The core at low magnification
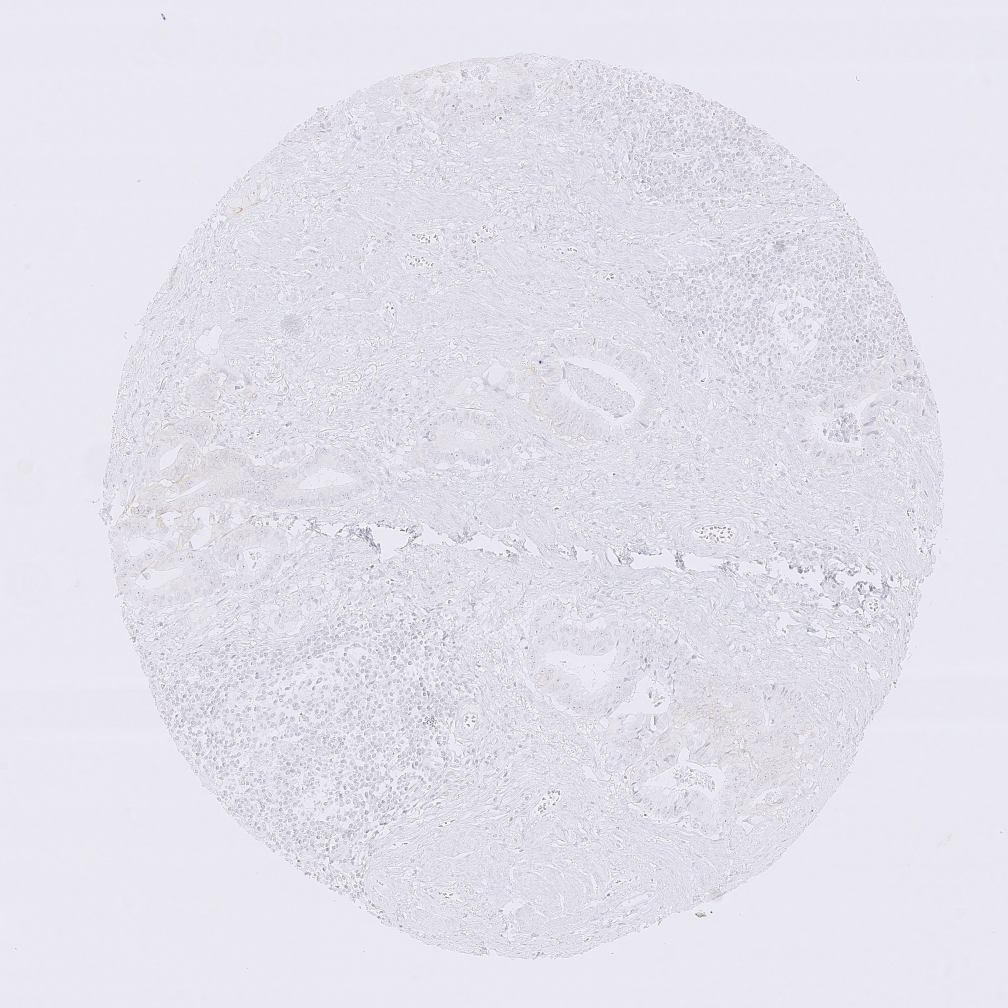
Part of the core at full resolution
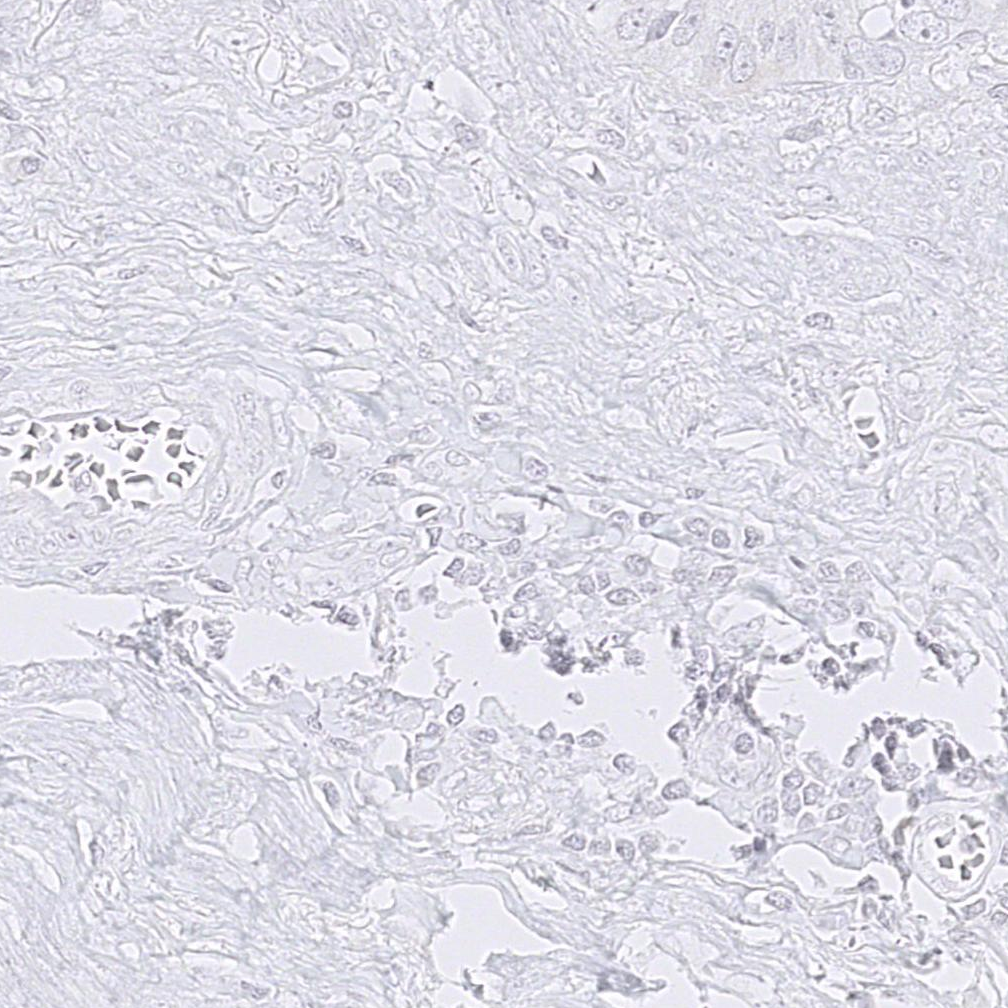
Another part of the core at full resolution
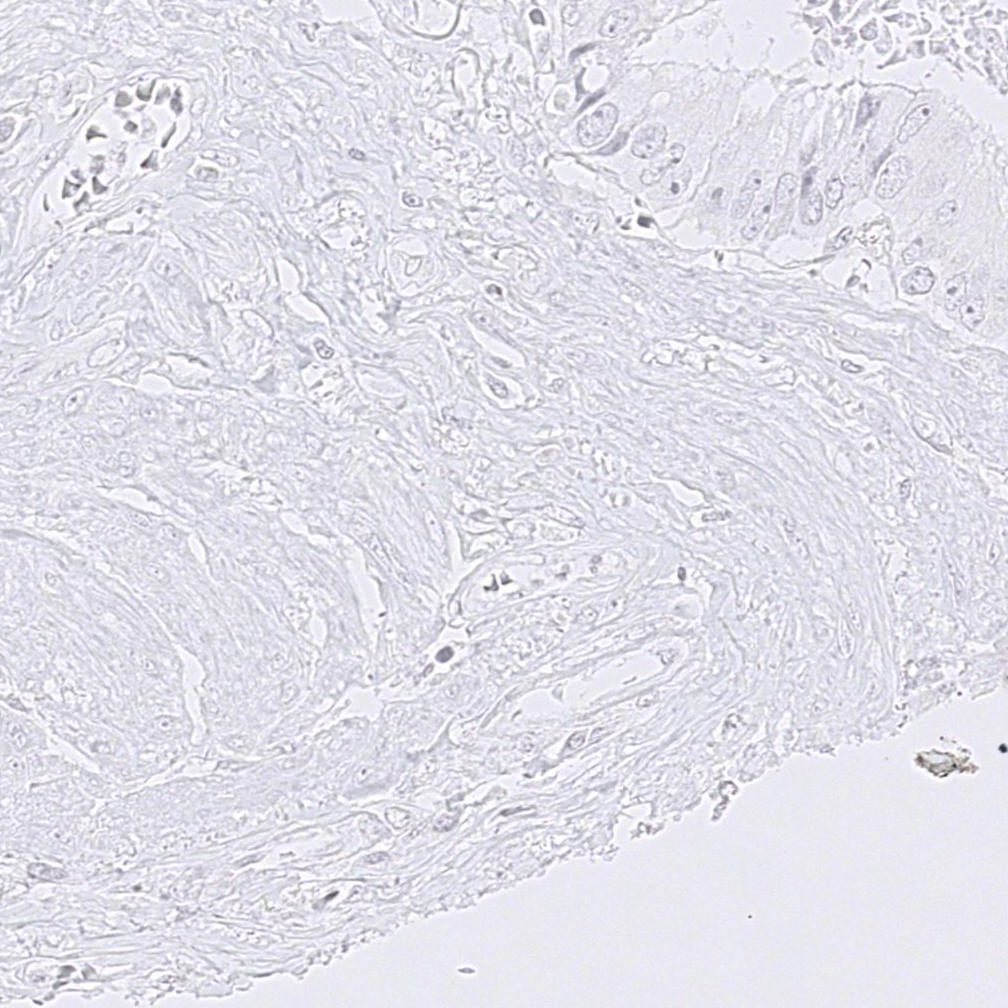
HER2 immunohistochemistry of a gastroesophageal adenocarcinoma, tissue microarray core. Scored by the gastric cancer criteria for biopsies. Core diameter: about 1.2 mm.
{"her2_score": "0", "interpretation": "negative"}